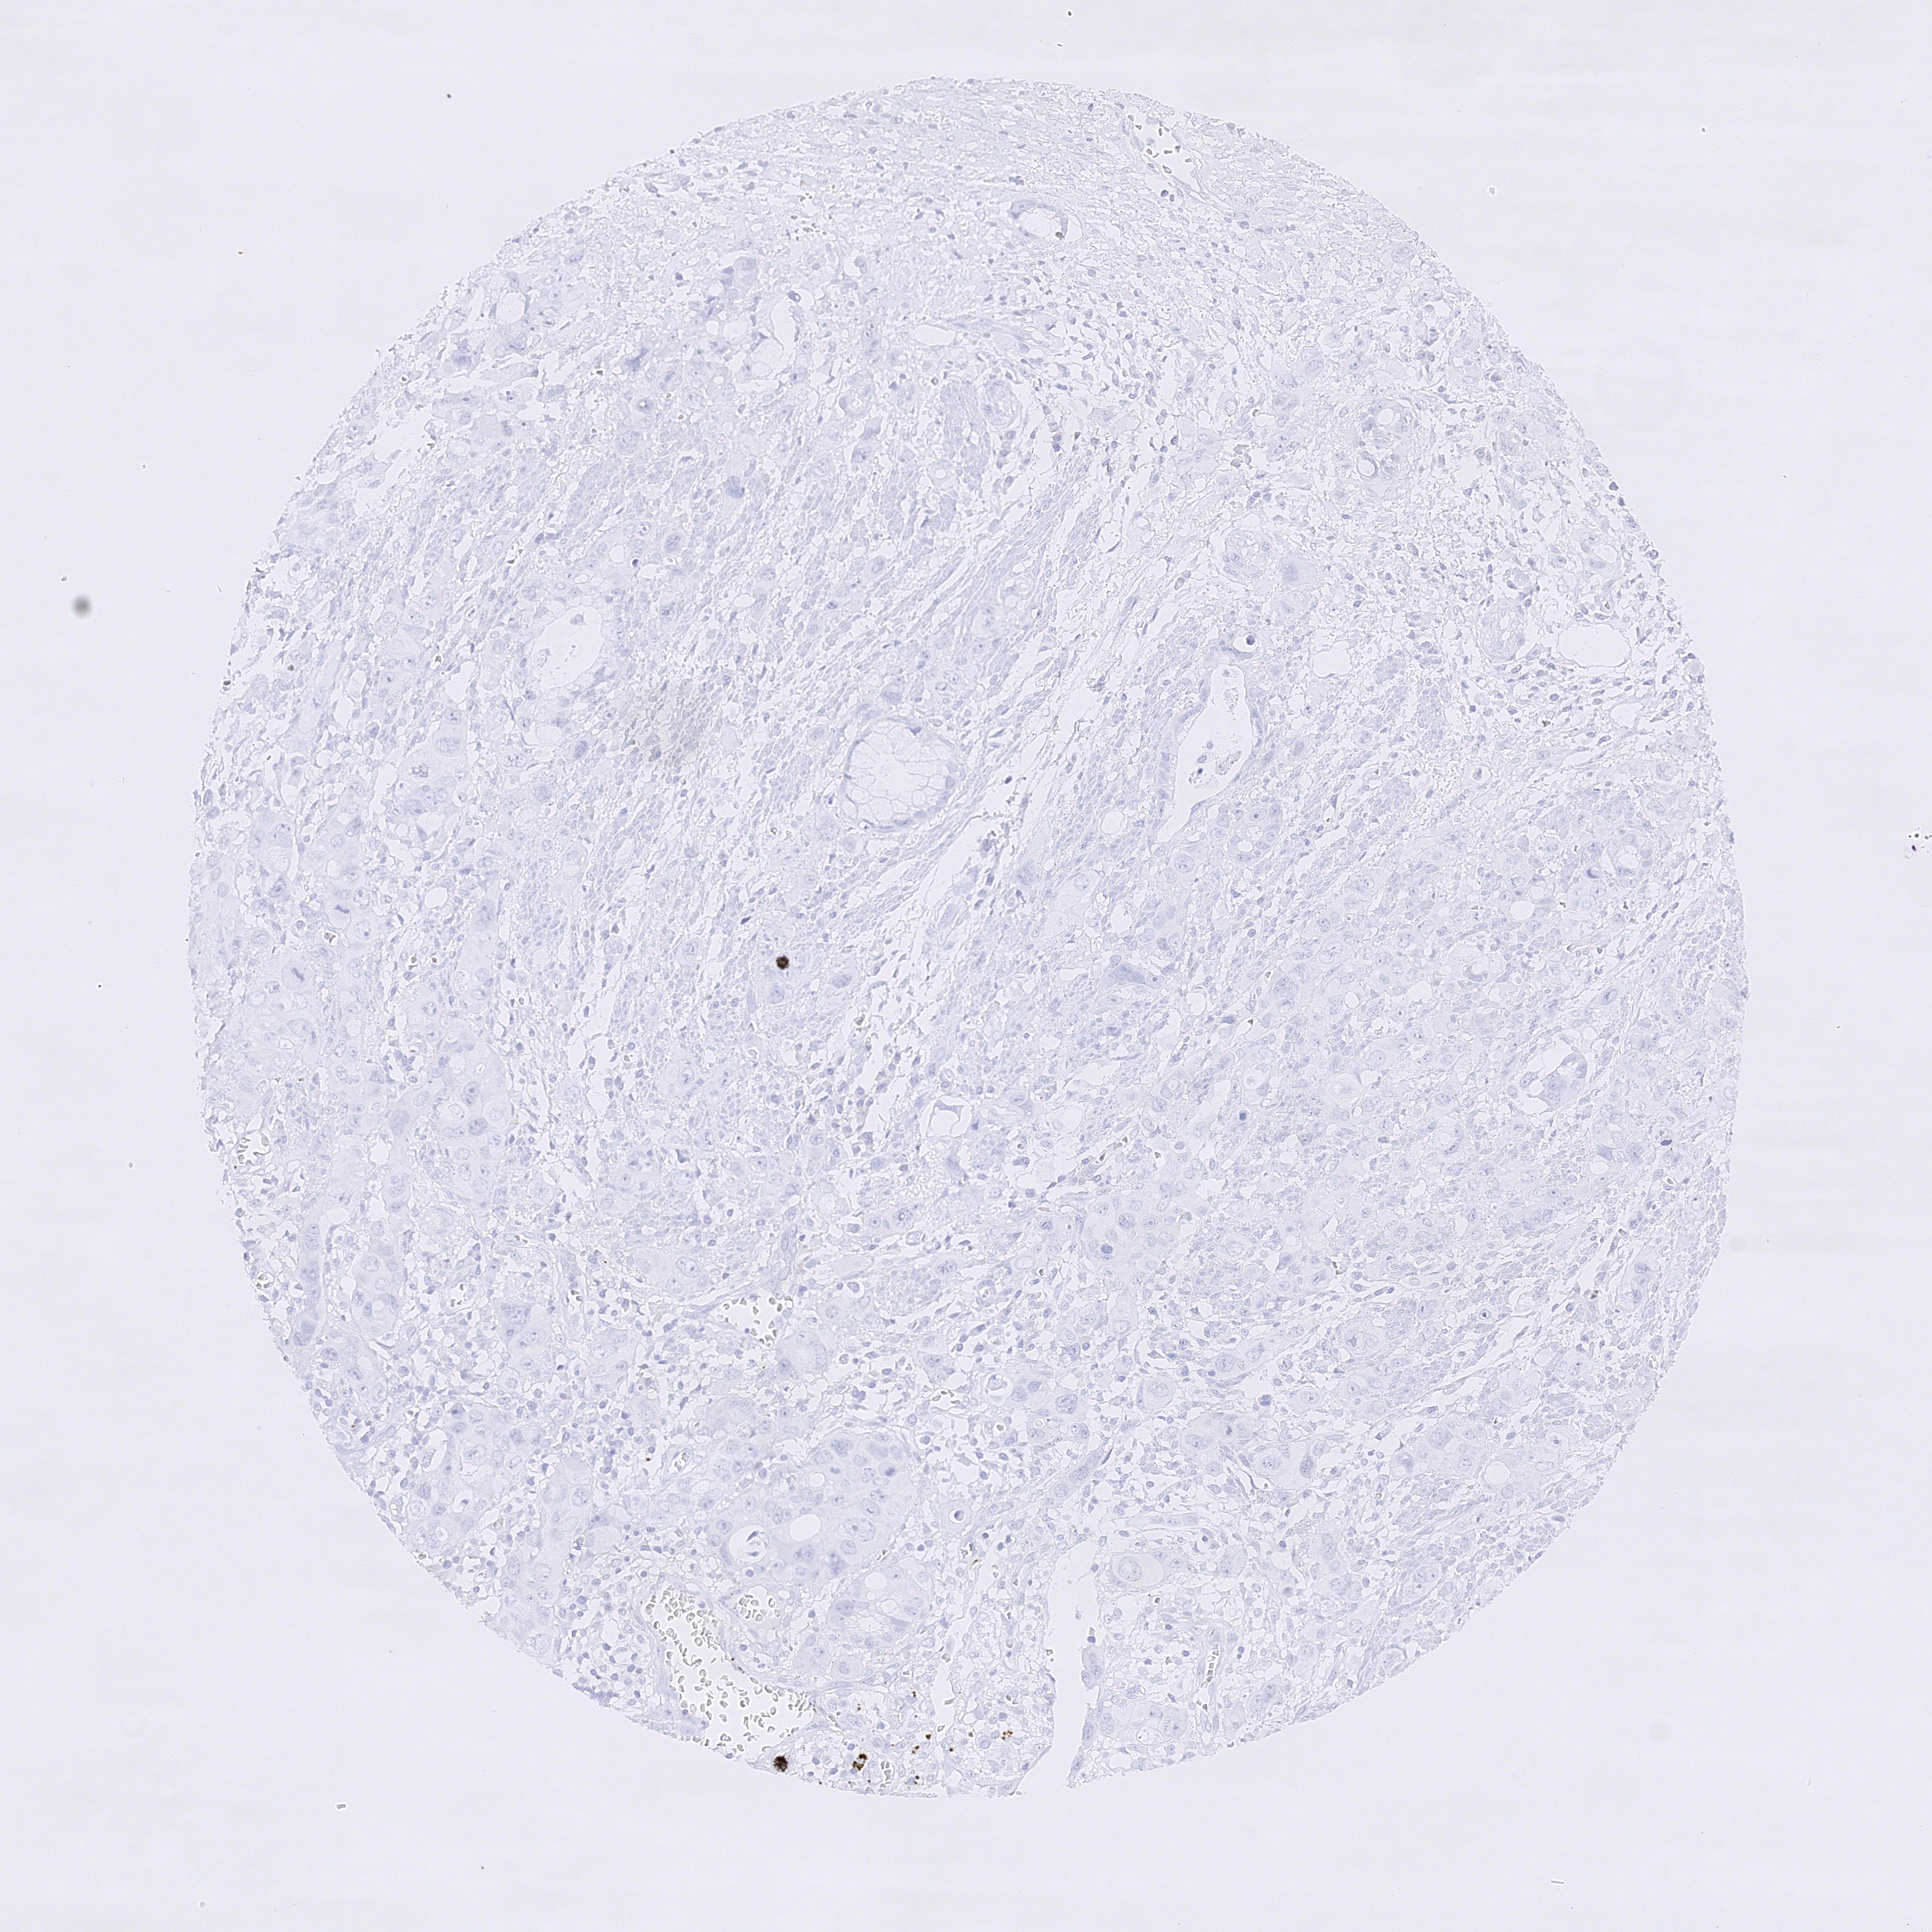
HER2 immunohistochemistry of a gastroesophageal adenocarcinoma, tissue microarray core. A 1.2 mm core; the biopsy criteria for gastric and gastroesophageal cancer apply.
IHC score: 0
Interpretation: negative